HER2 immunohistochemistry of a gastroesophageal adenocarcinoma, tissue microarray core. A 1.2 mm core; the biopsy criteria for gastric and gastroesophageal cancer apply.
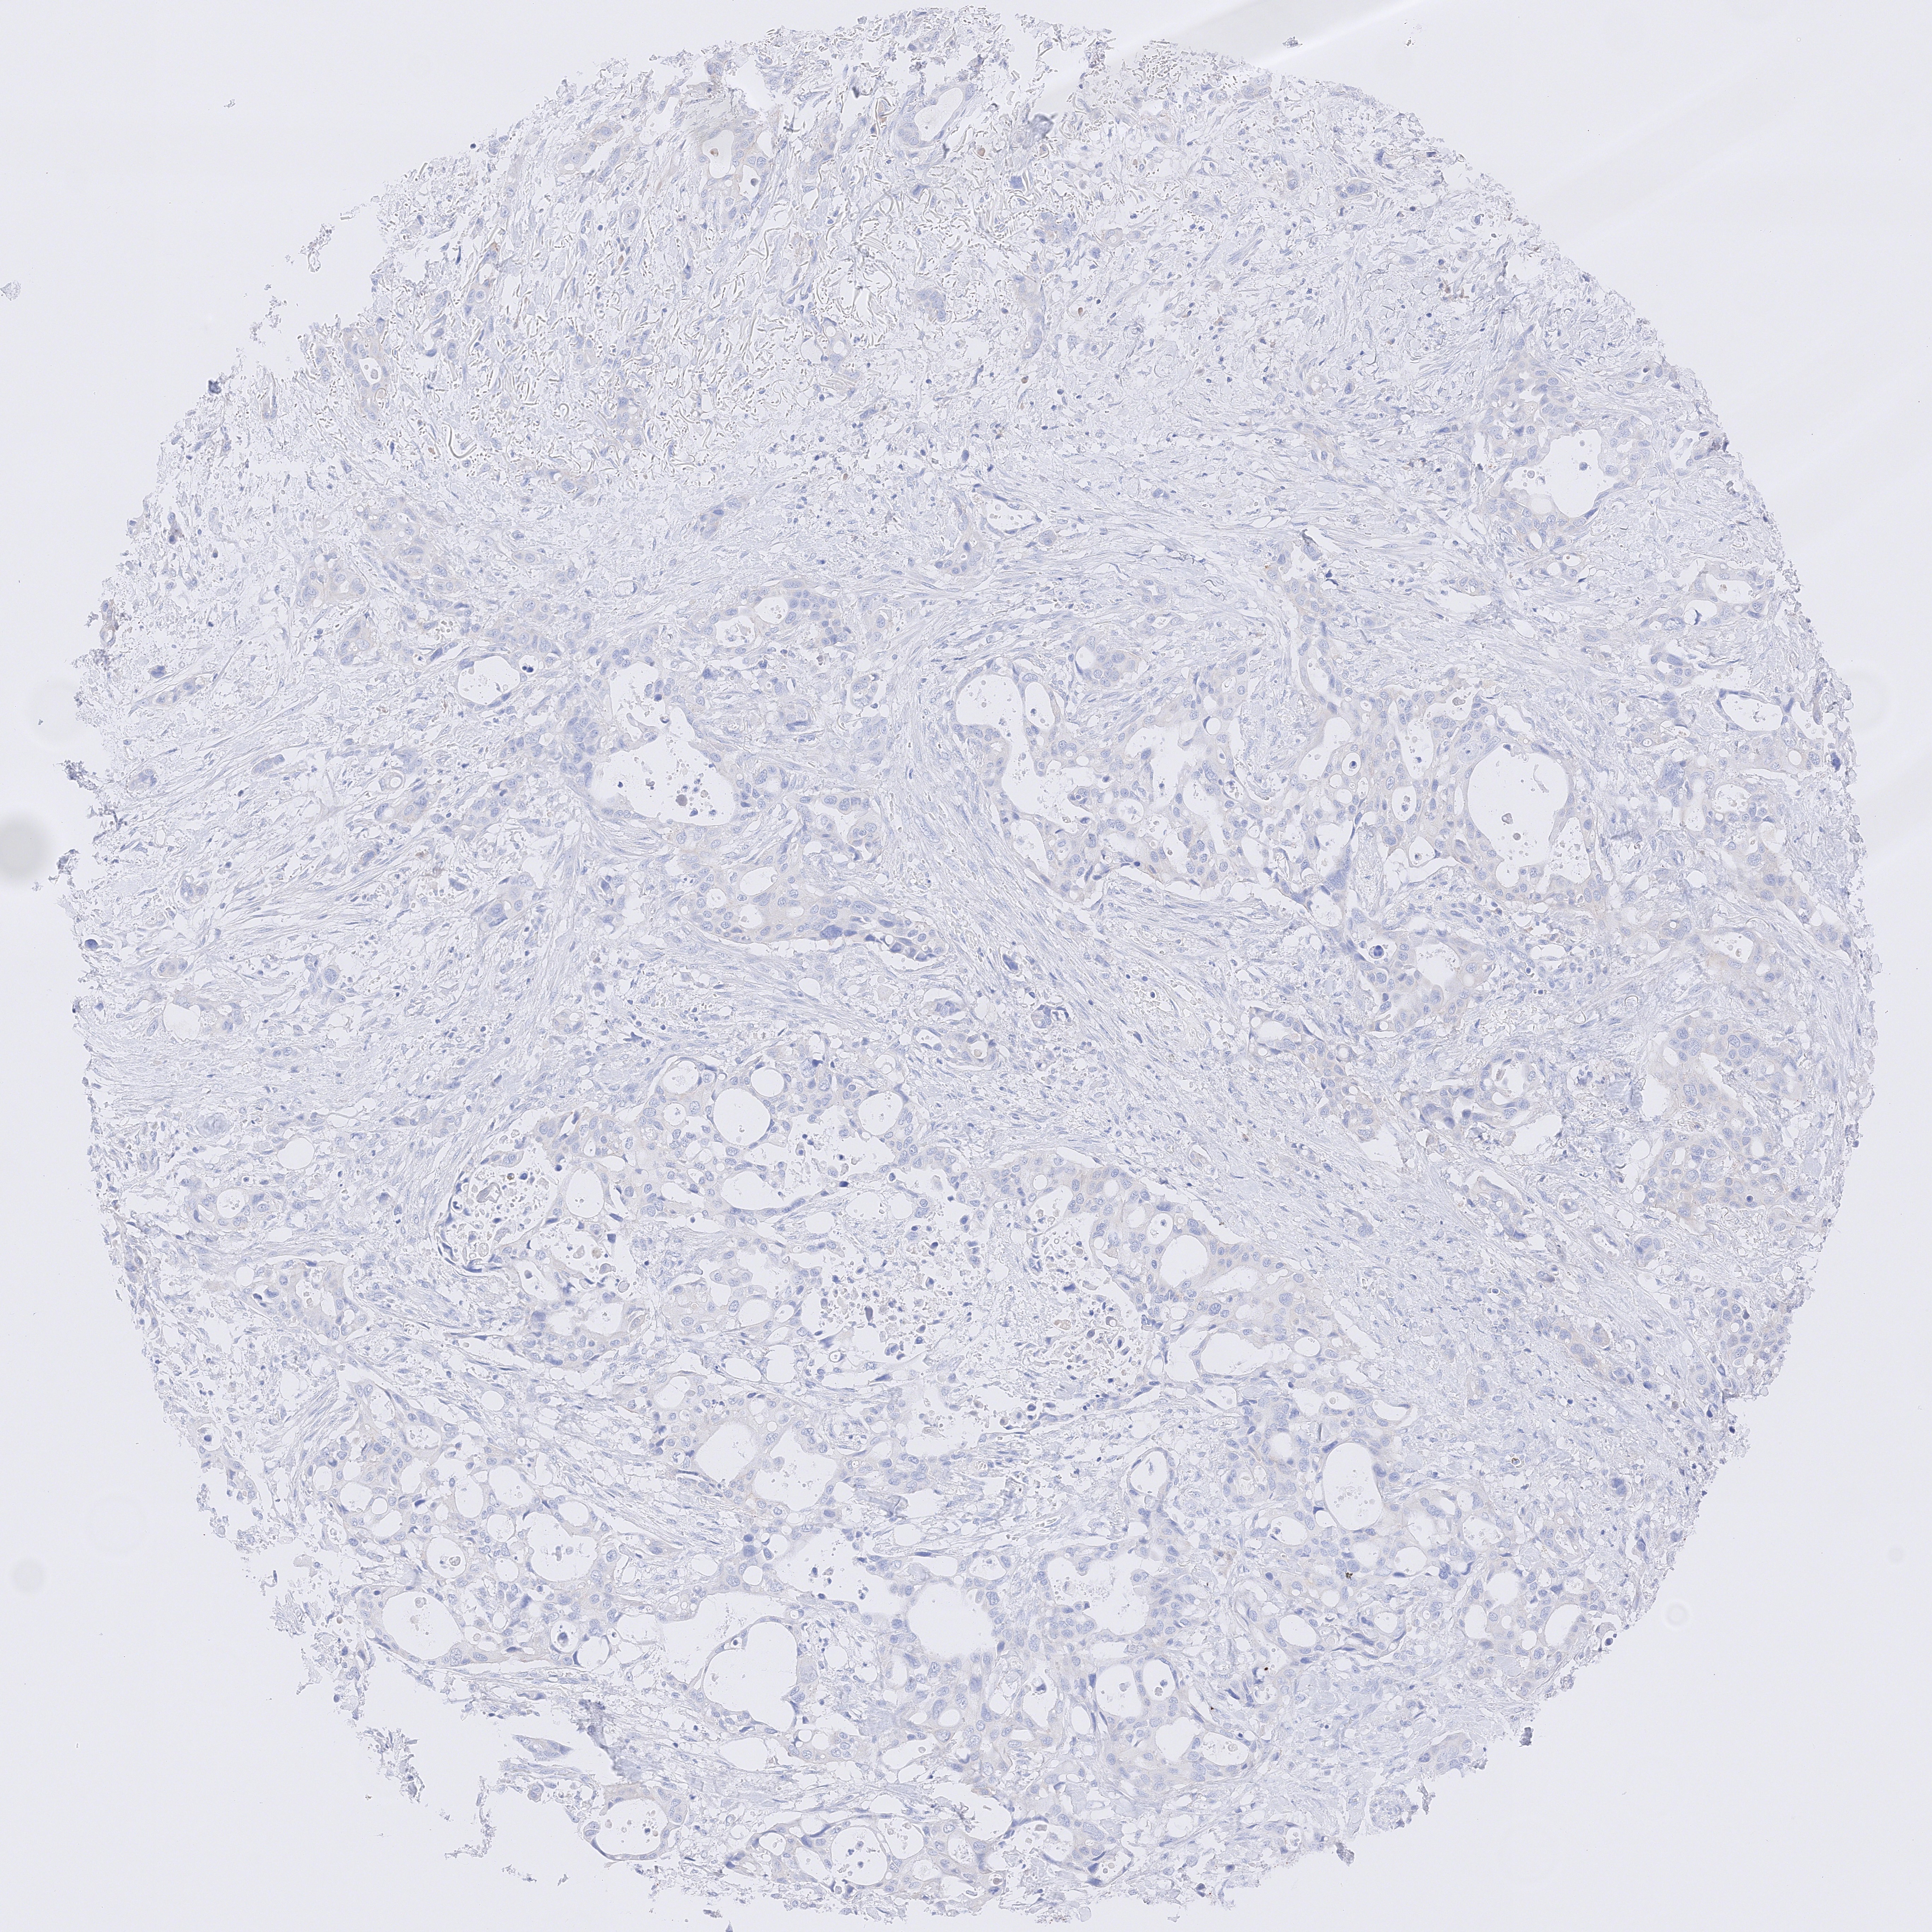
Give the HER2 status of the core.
The core is HER2-negative.